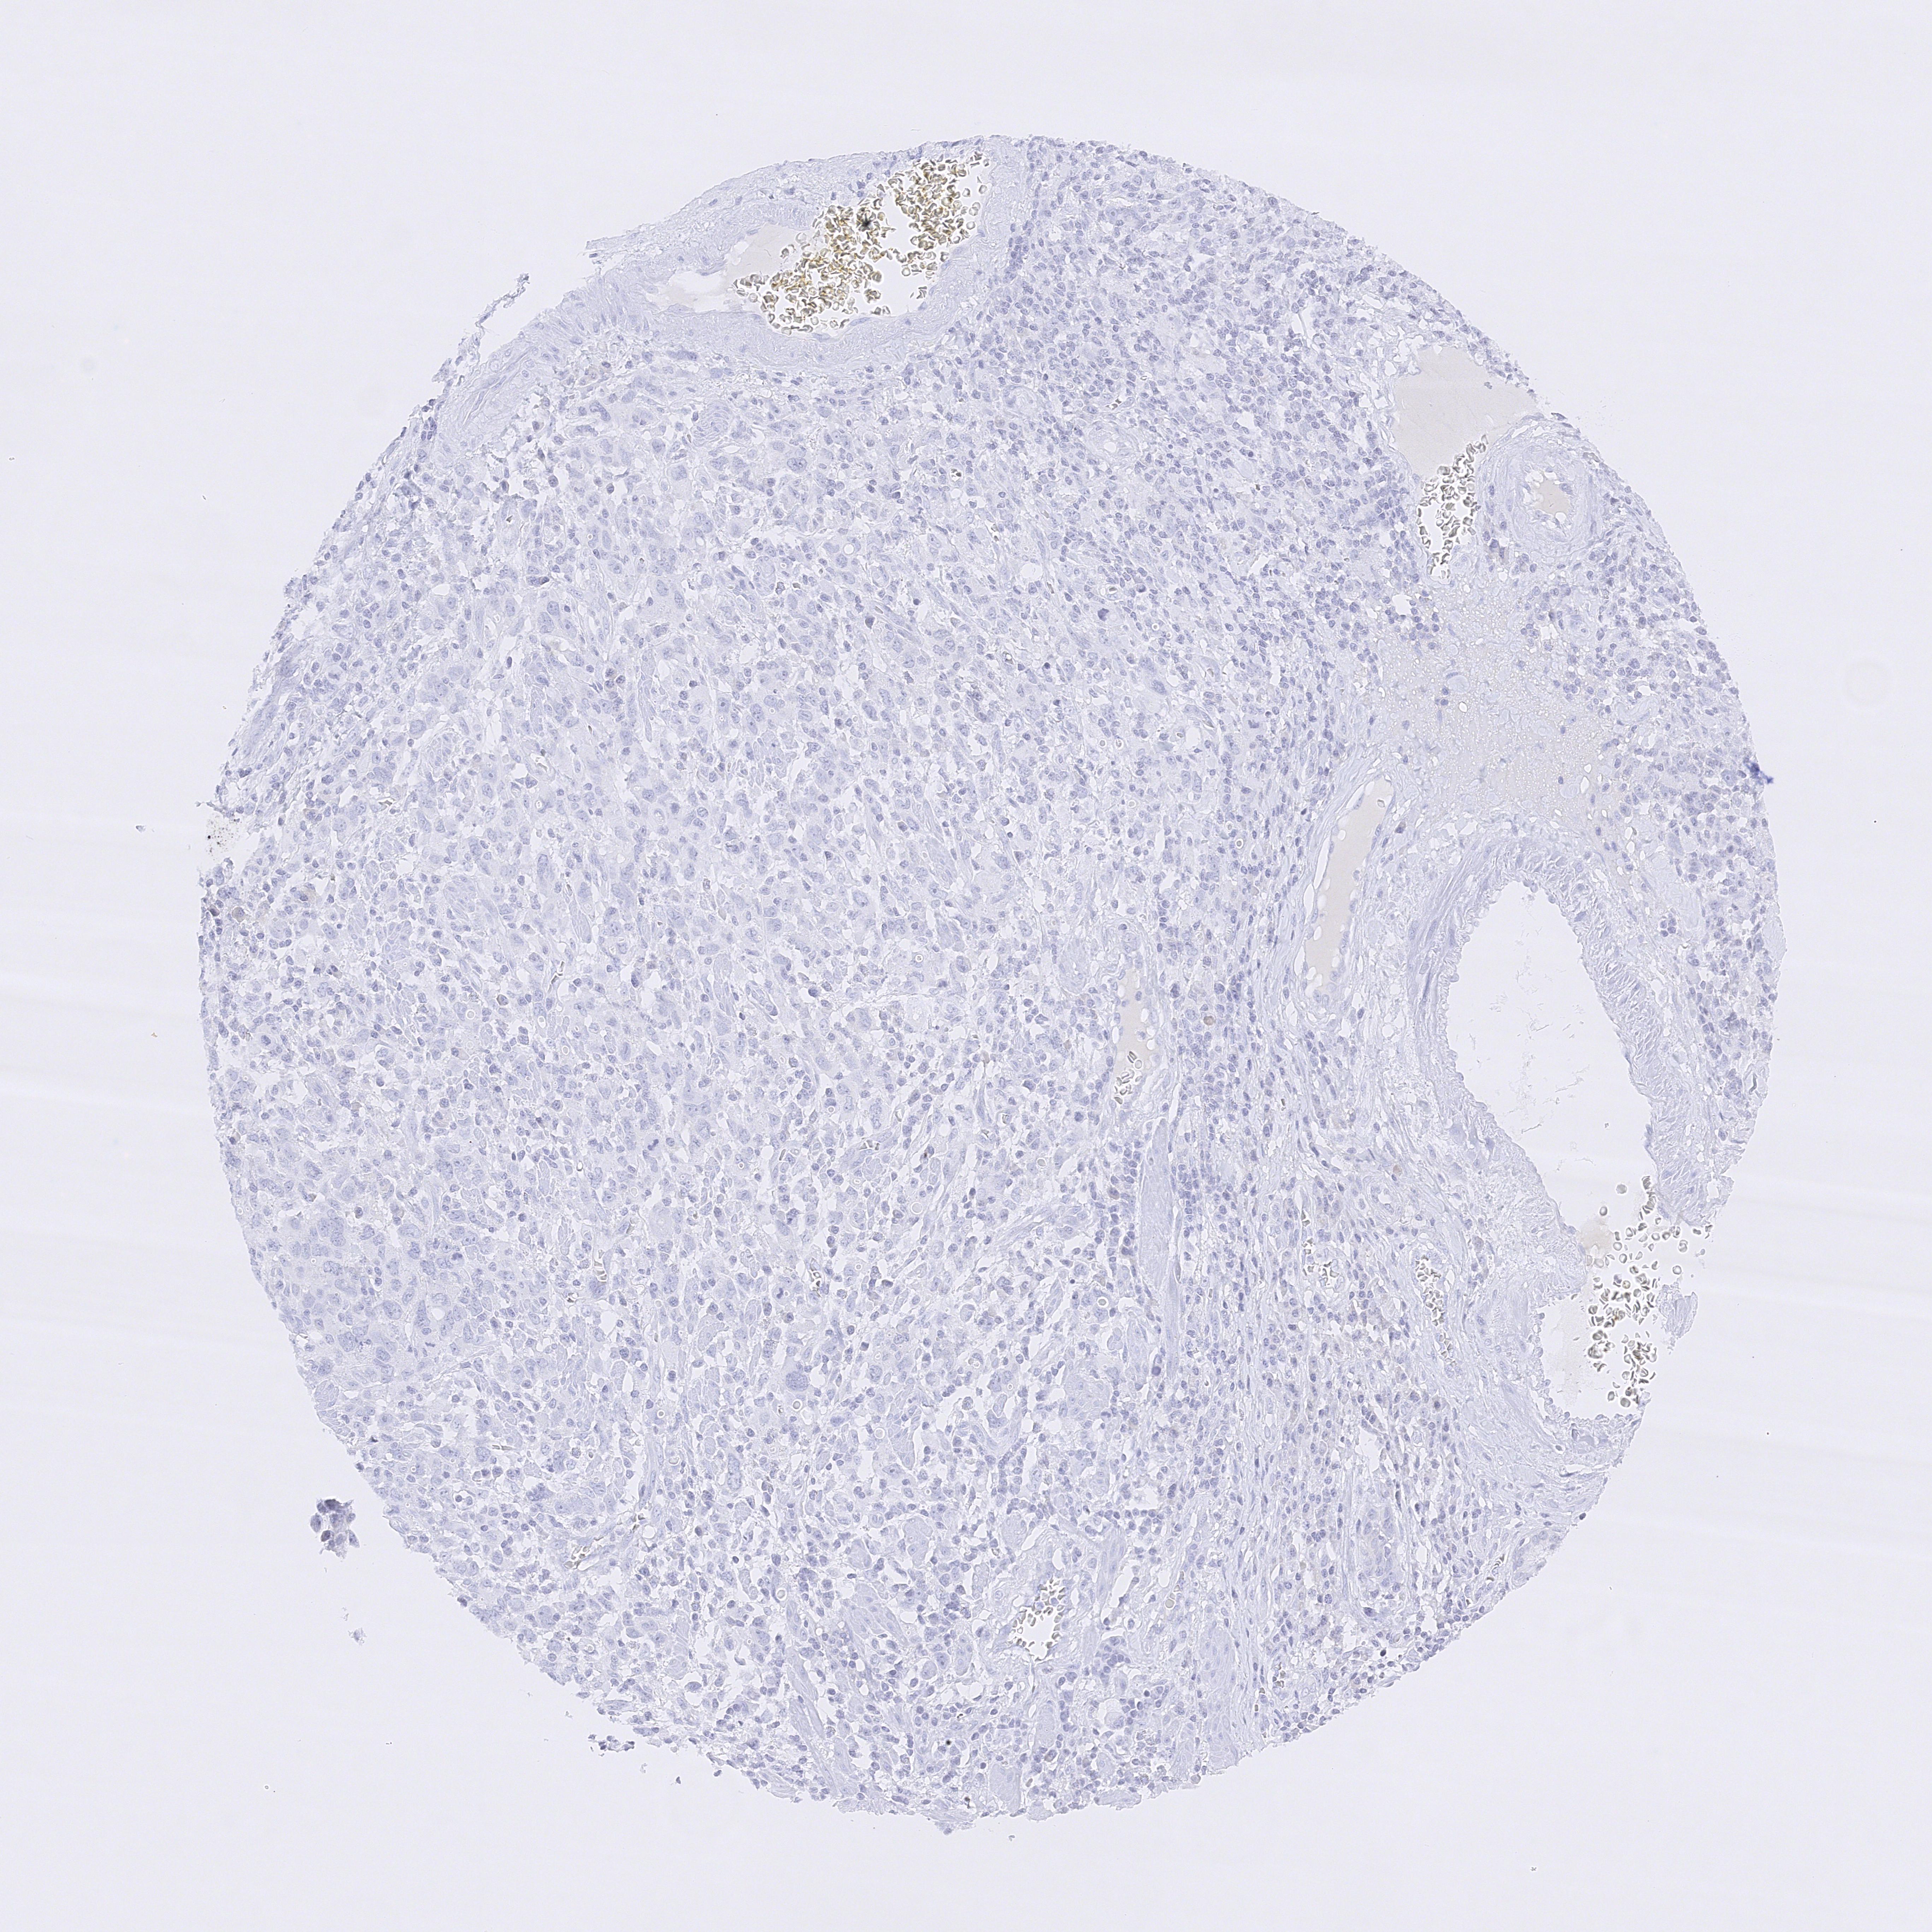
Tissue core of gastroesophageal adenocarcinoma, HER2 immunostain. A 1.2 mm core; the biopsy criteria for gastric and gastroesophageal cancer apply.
{"her2_score": "0", "interpretation": "negative"}